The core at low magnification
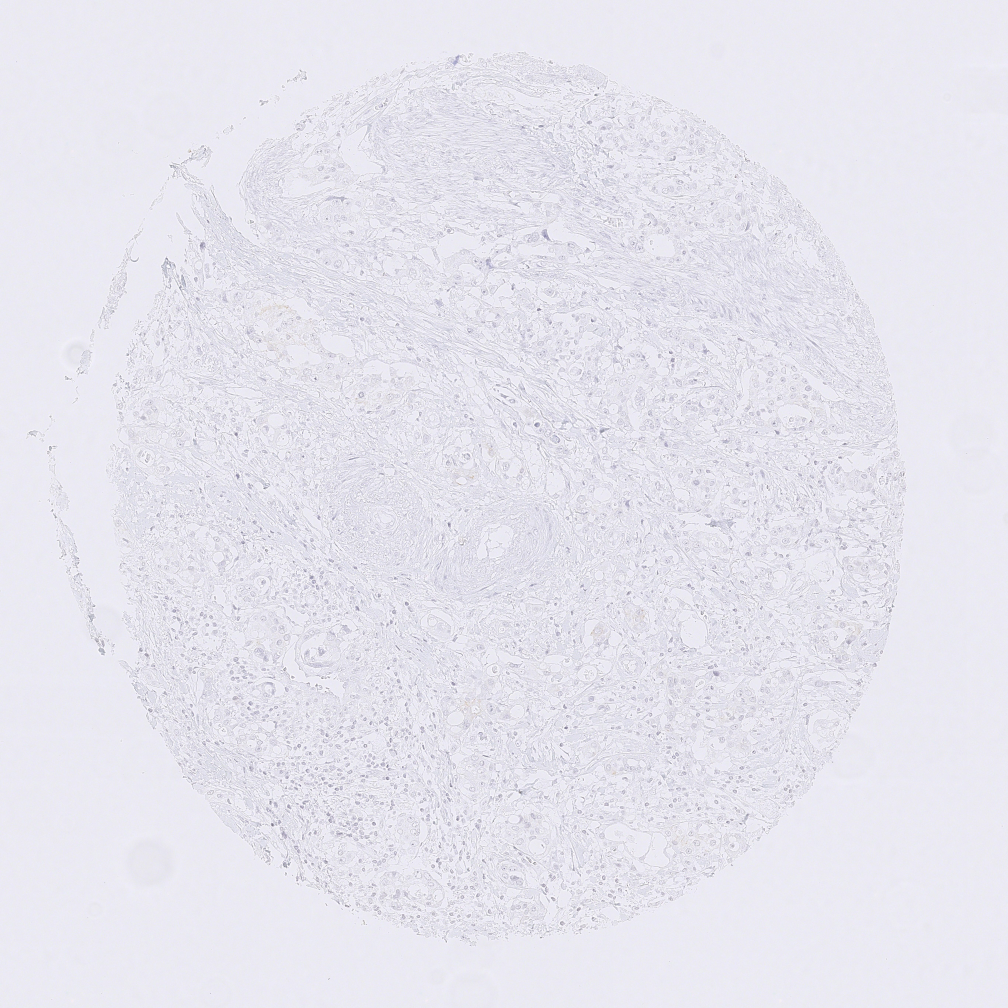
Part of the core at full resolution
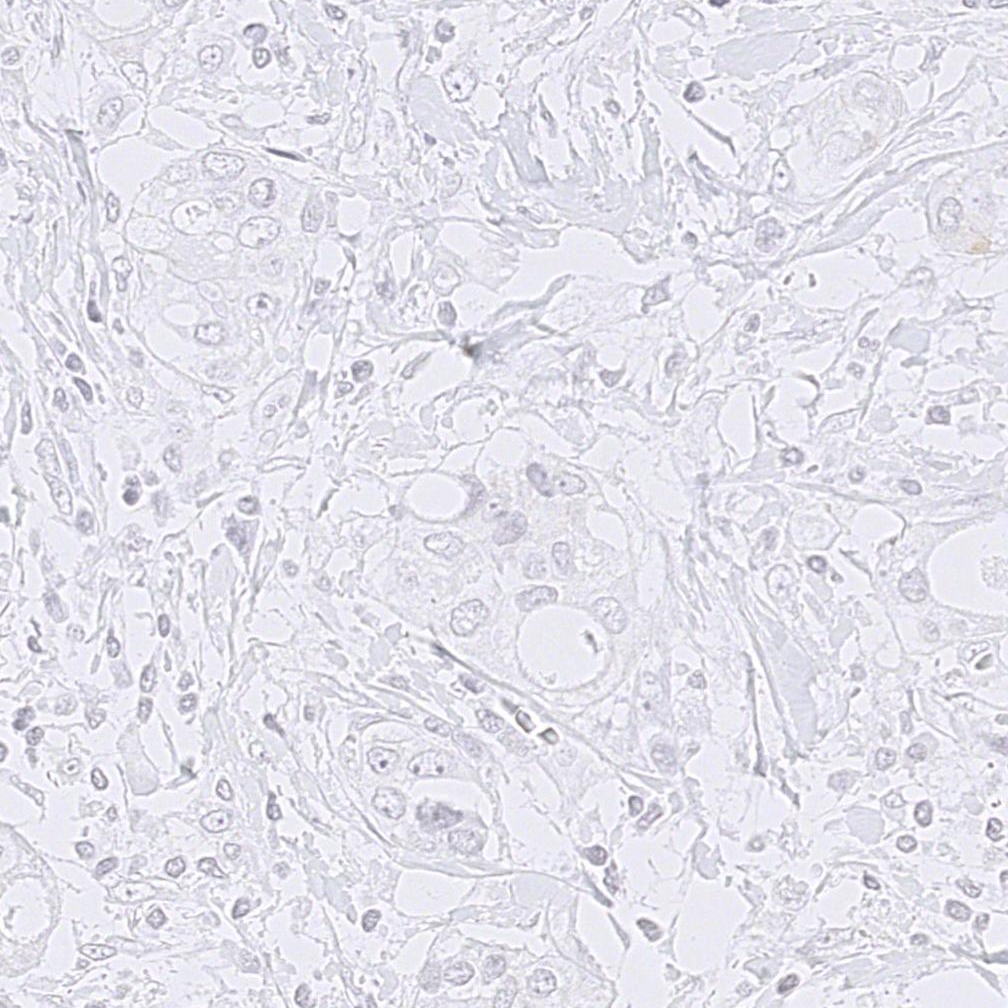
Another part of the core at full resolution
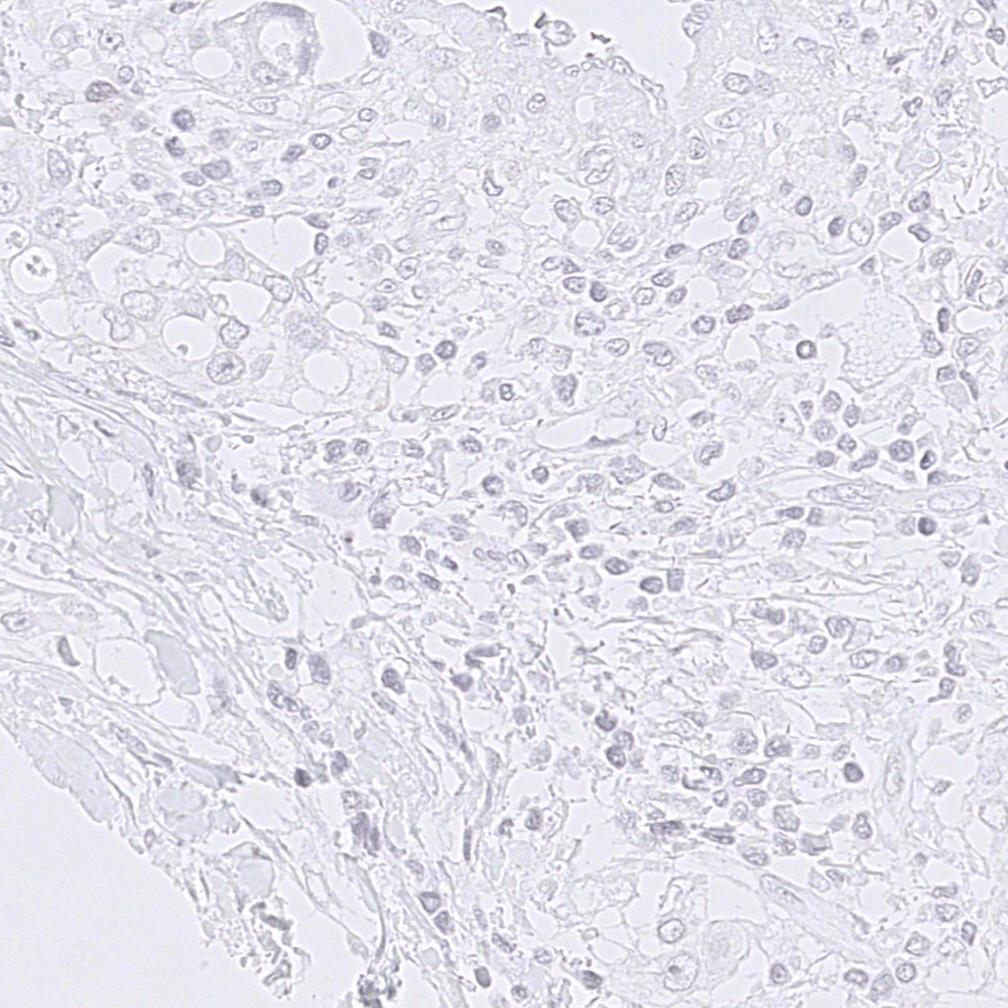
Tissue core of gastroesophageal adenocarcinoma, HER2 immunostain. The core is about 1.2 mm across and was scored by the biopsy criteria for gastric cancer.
IHC score 0, defined as no membrane staining, or staining in fewer than 5 tumor cells. The result is negative.